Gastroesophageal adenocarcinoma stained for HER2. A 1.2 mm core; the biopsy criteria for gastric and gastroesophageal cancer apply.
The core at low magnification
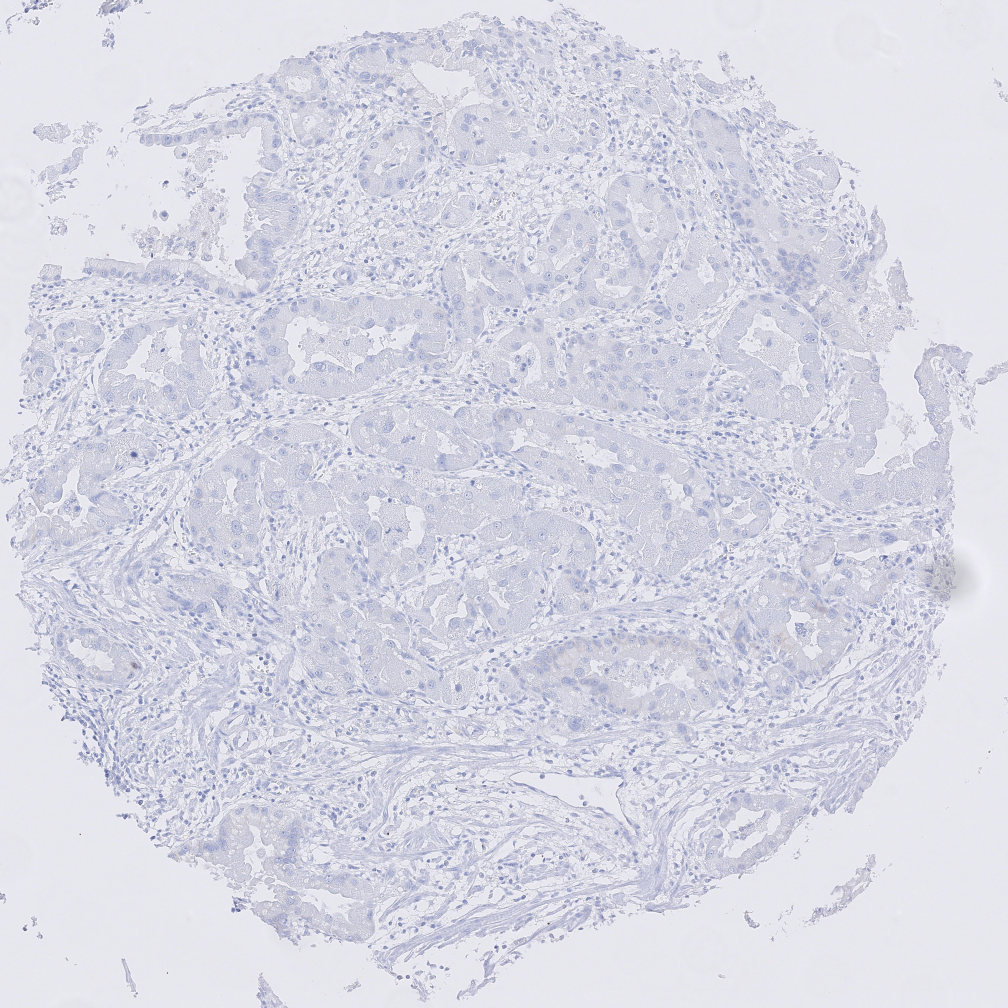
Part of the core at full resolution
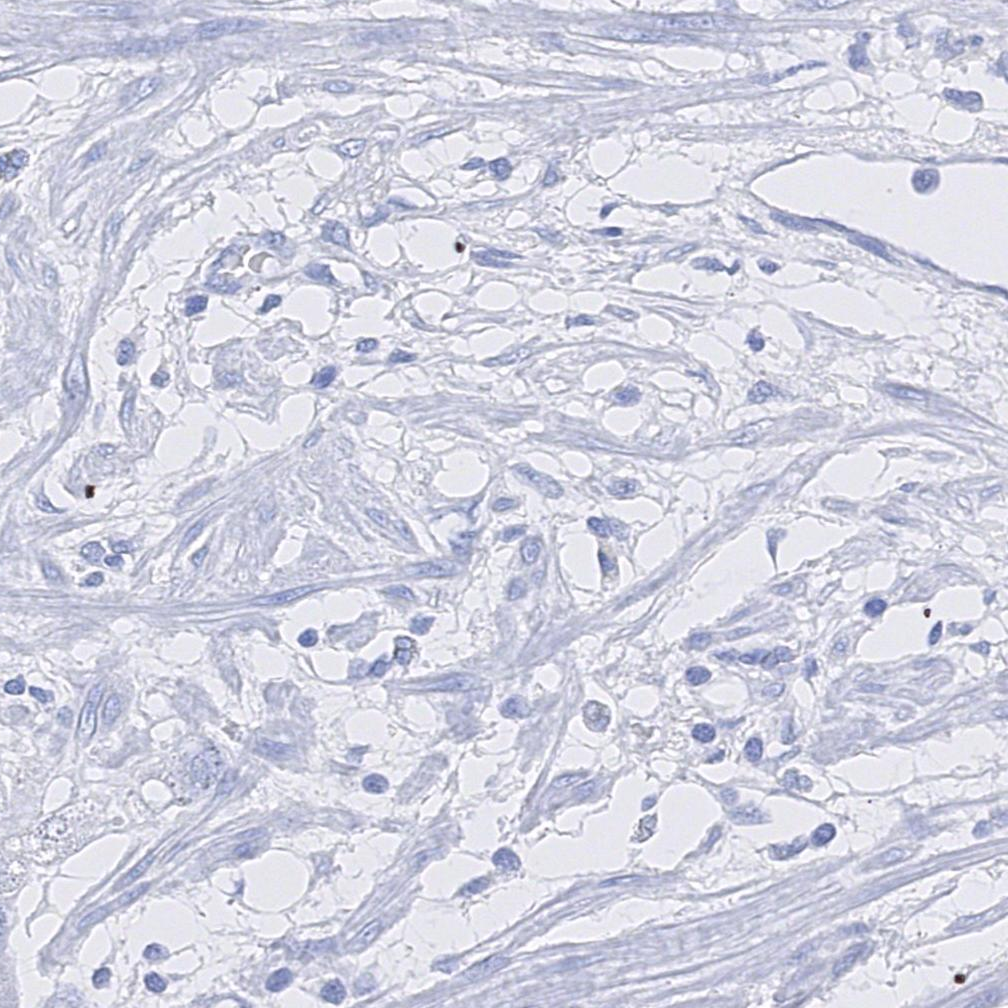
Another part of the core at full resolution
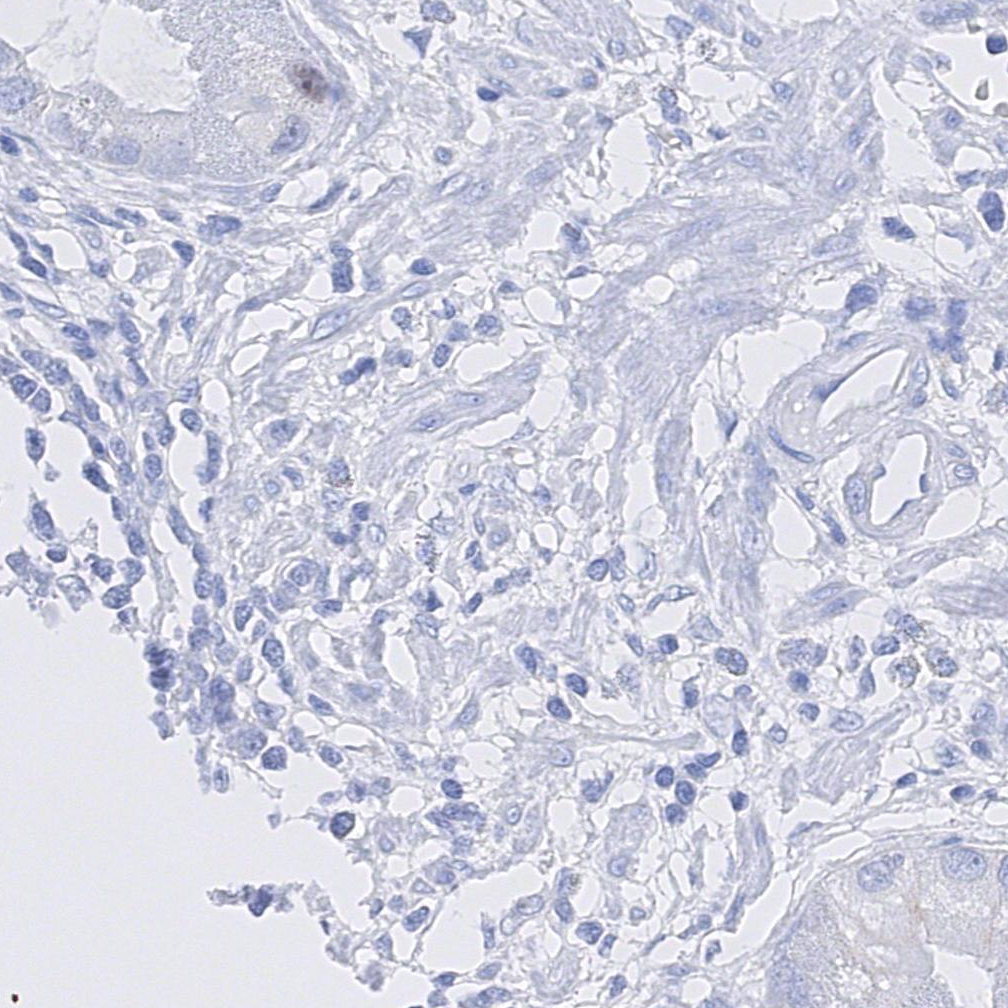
HER2 status: negative